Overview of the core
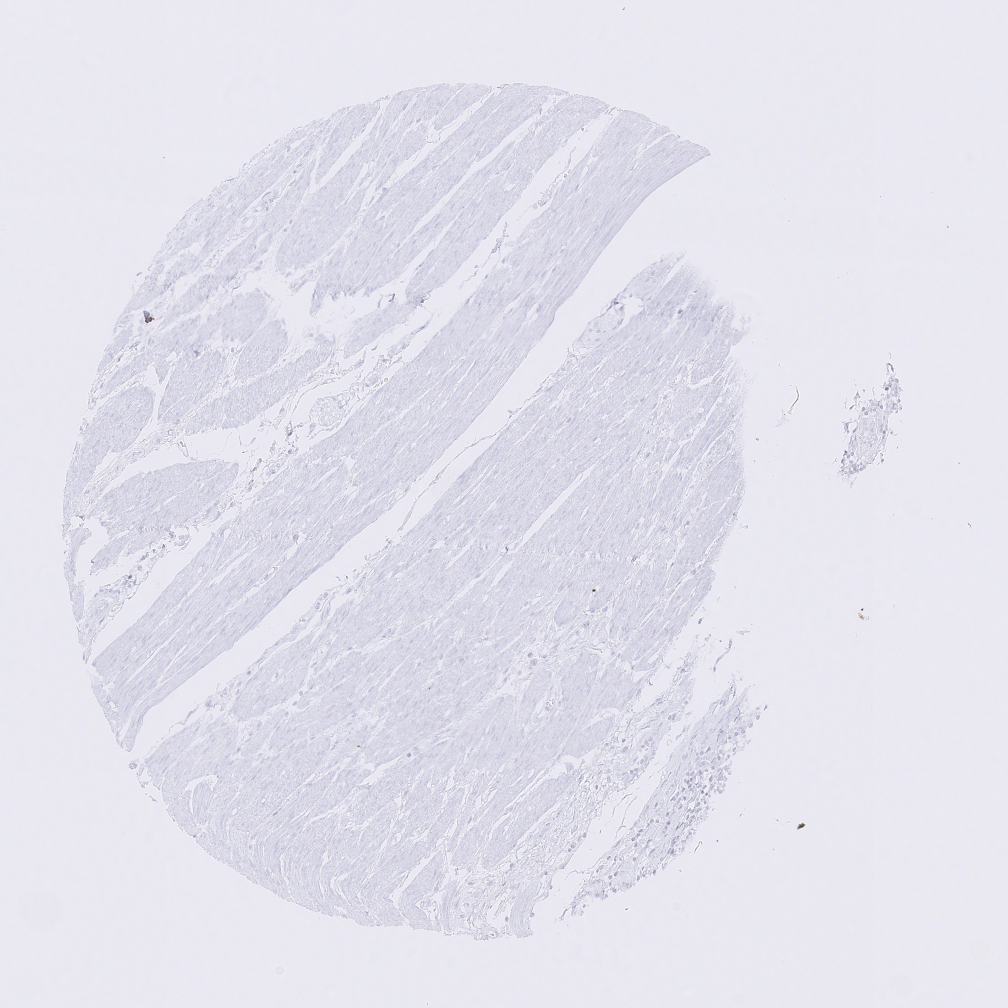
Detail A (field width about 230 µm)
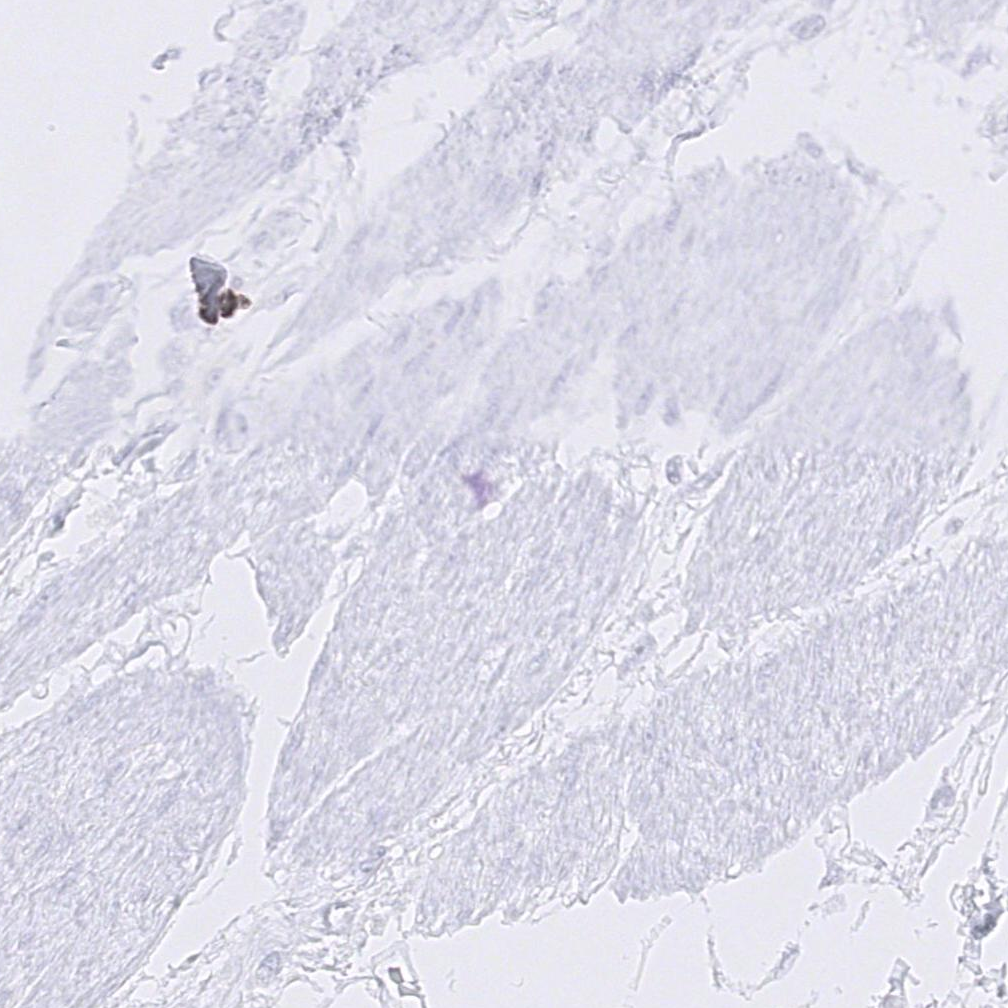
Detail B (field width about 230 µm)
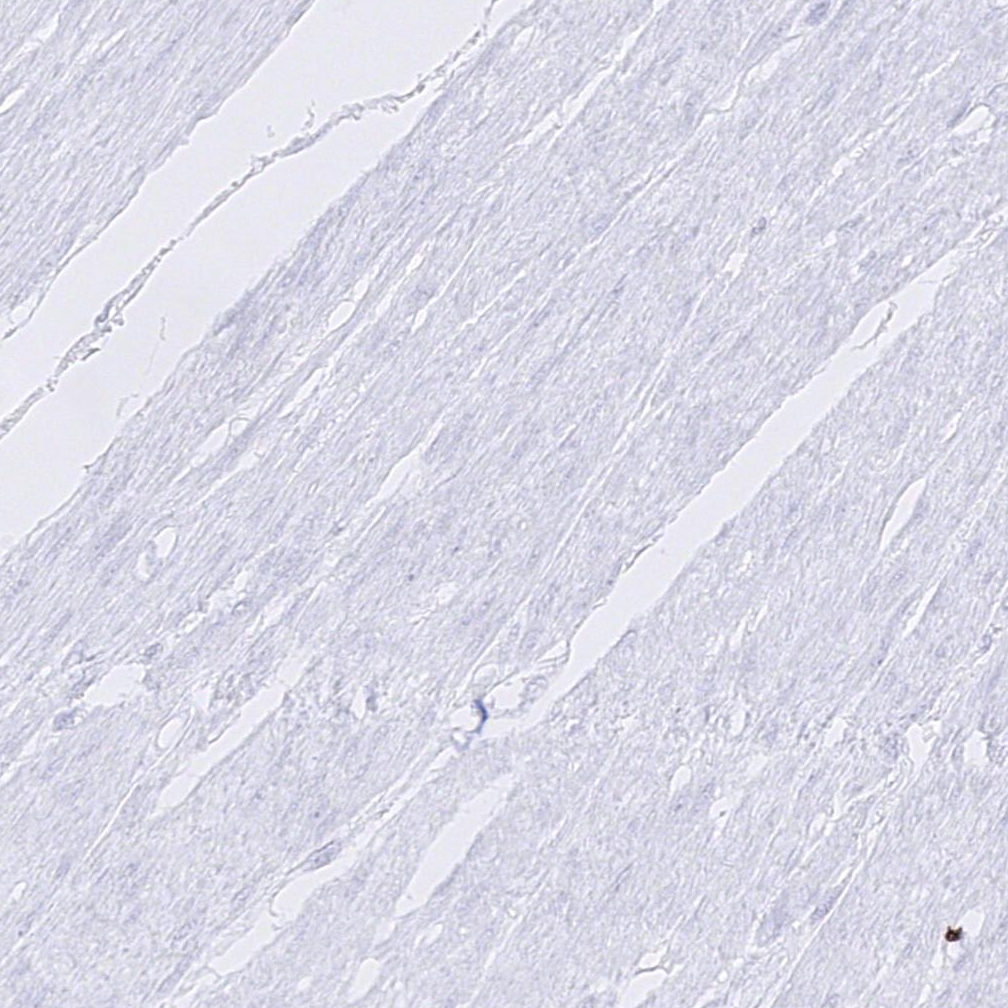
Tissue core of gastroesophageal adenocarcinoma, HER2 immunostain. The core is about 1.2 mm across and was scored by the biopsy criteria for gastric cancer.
HER2 IHC score: 0
Interpretation: negative